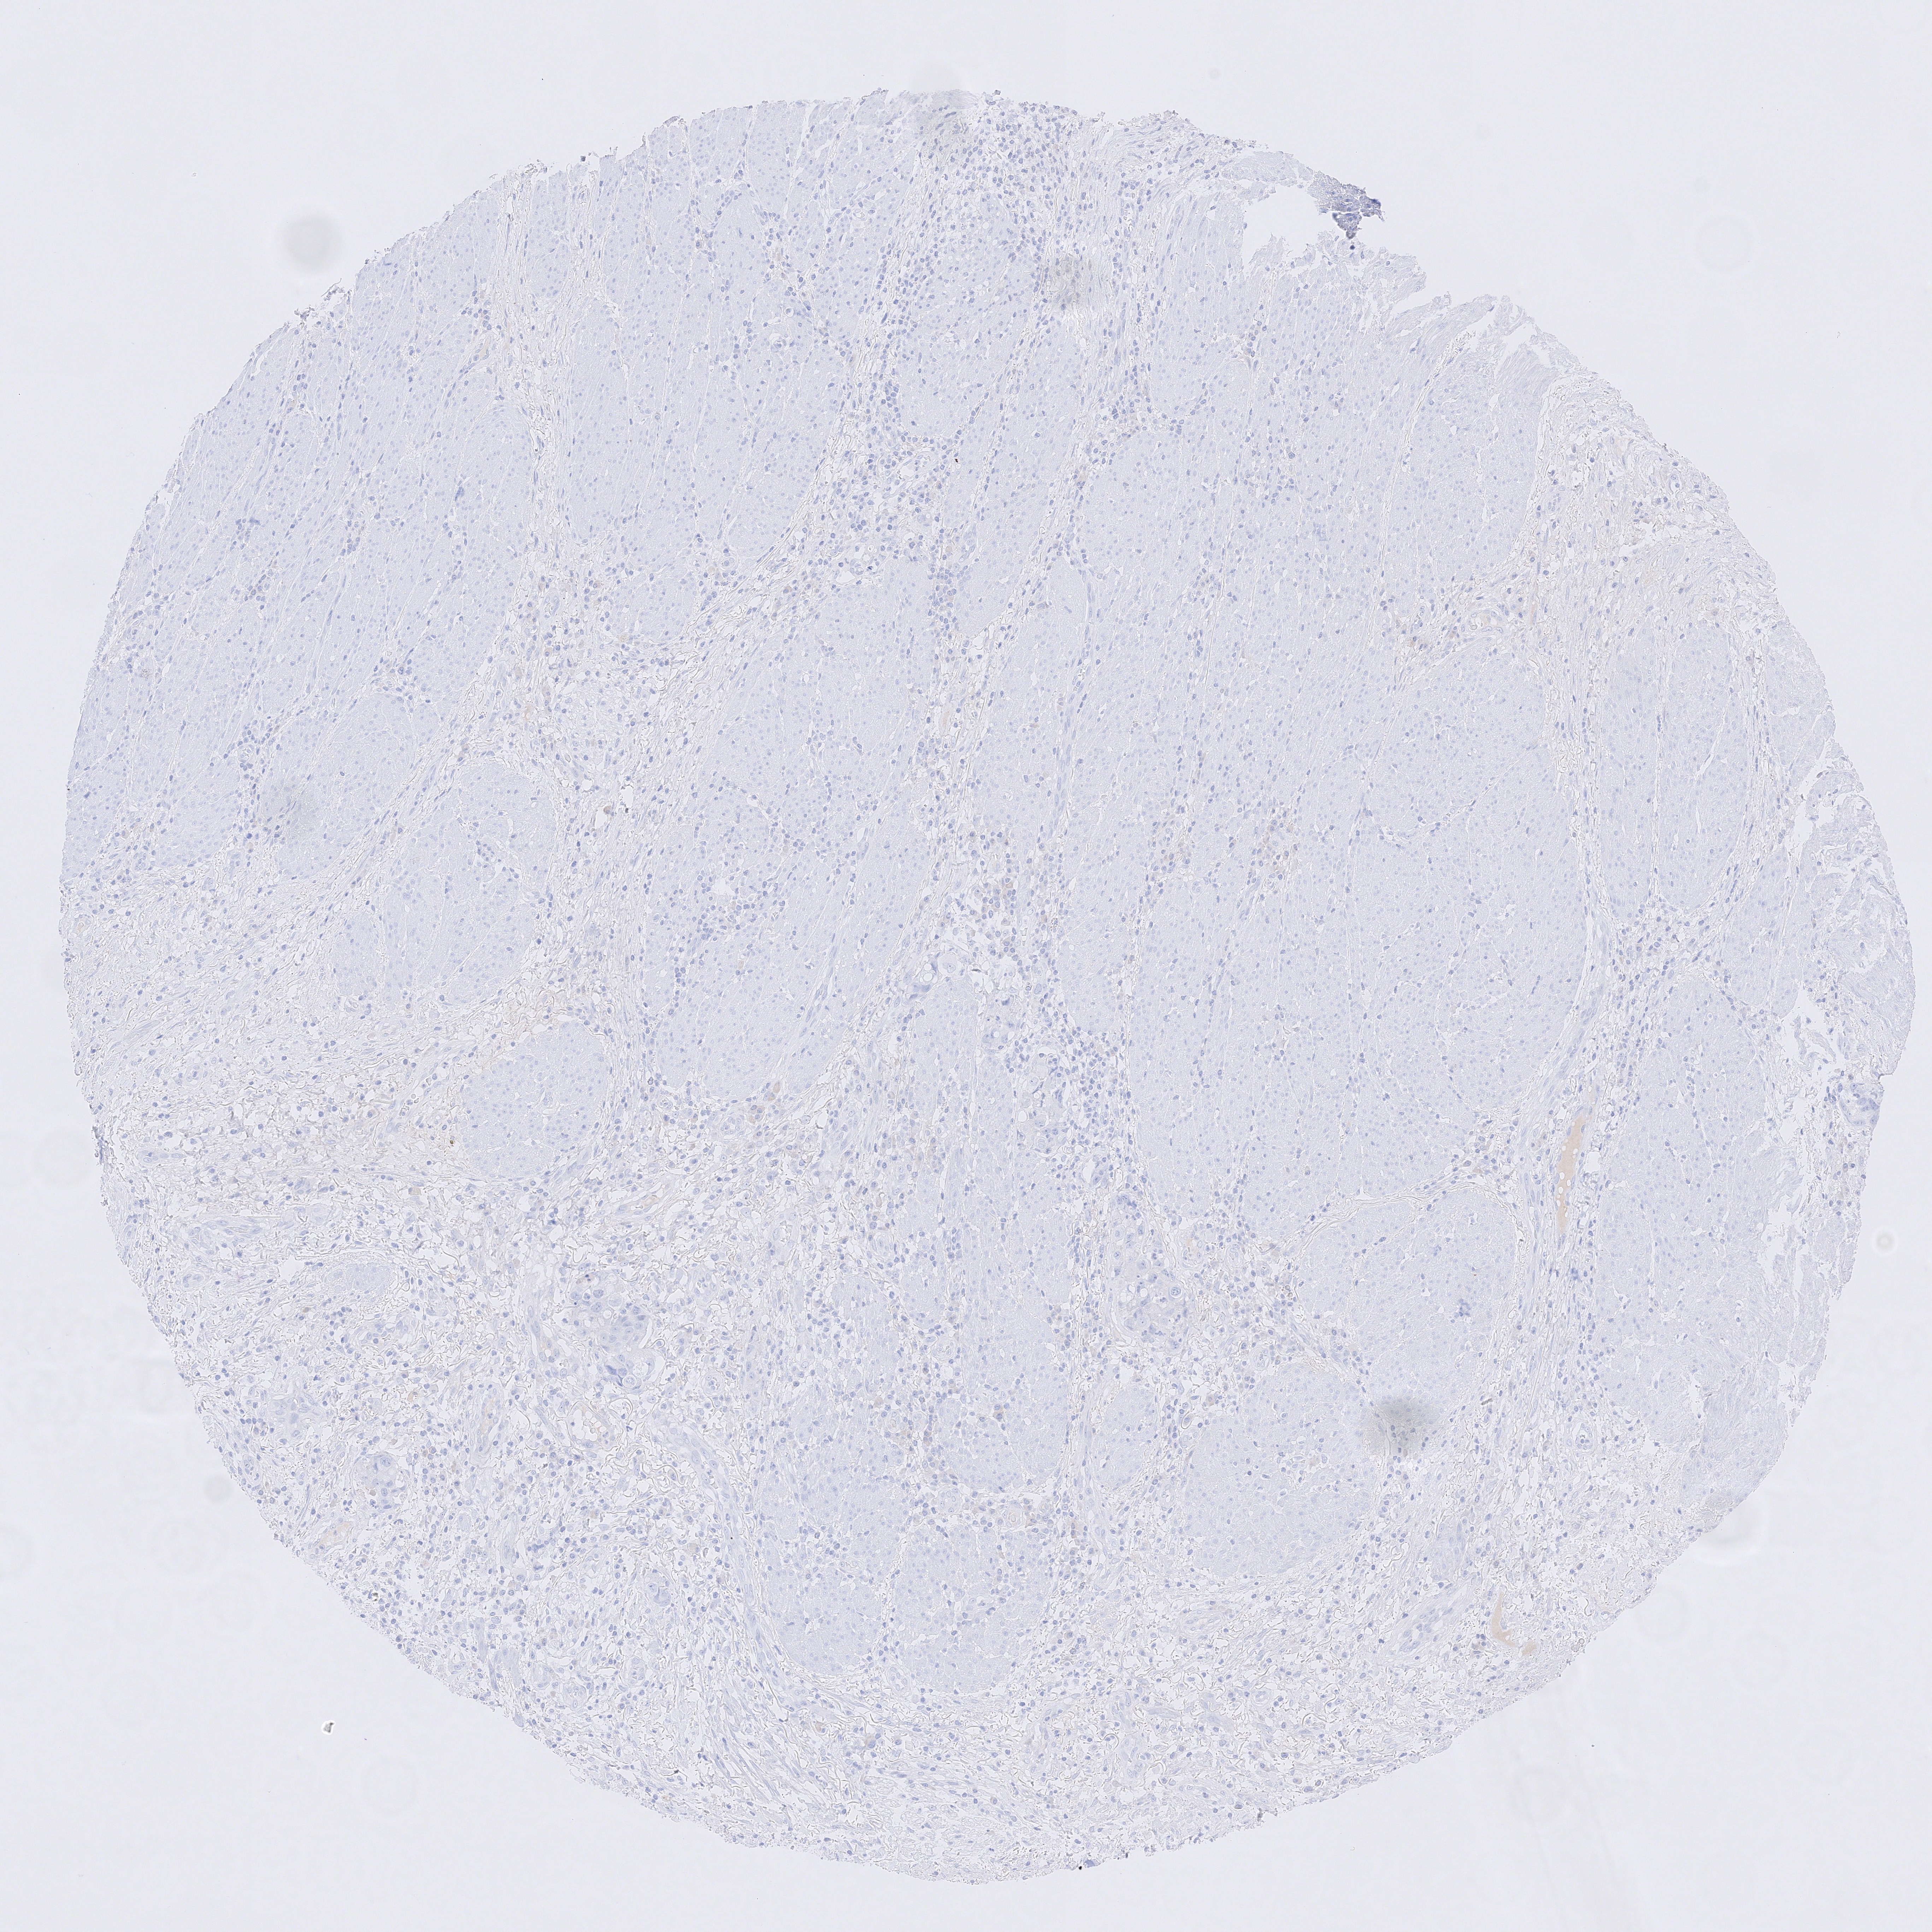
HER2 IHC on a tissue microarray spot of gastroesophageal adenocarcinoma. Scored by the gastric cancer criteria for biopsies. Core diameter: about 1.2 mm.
HER2 status: negative.